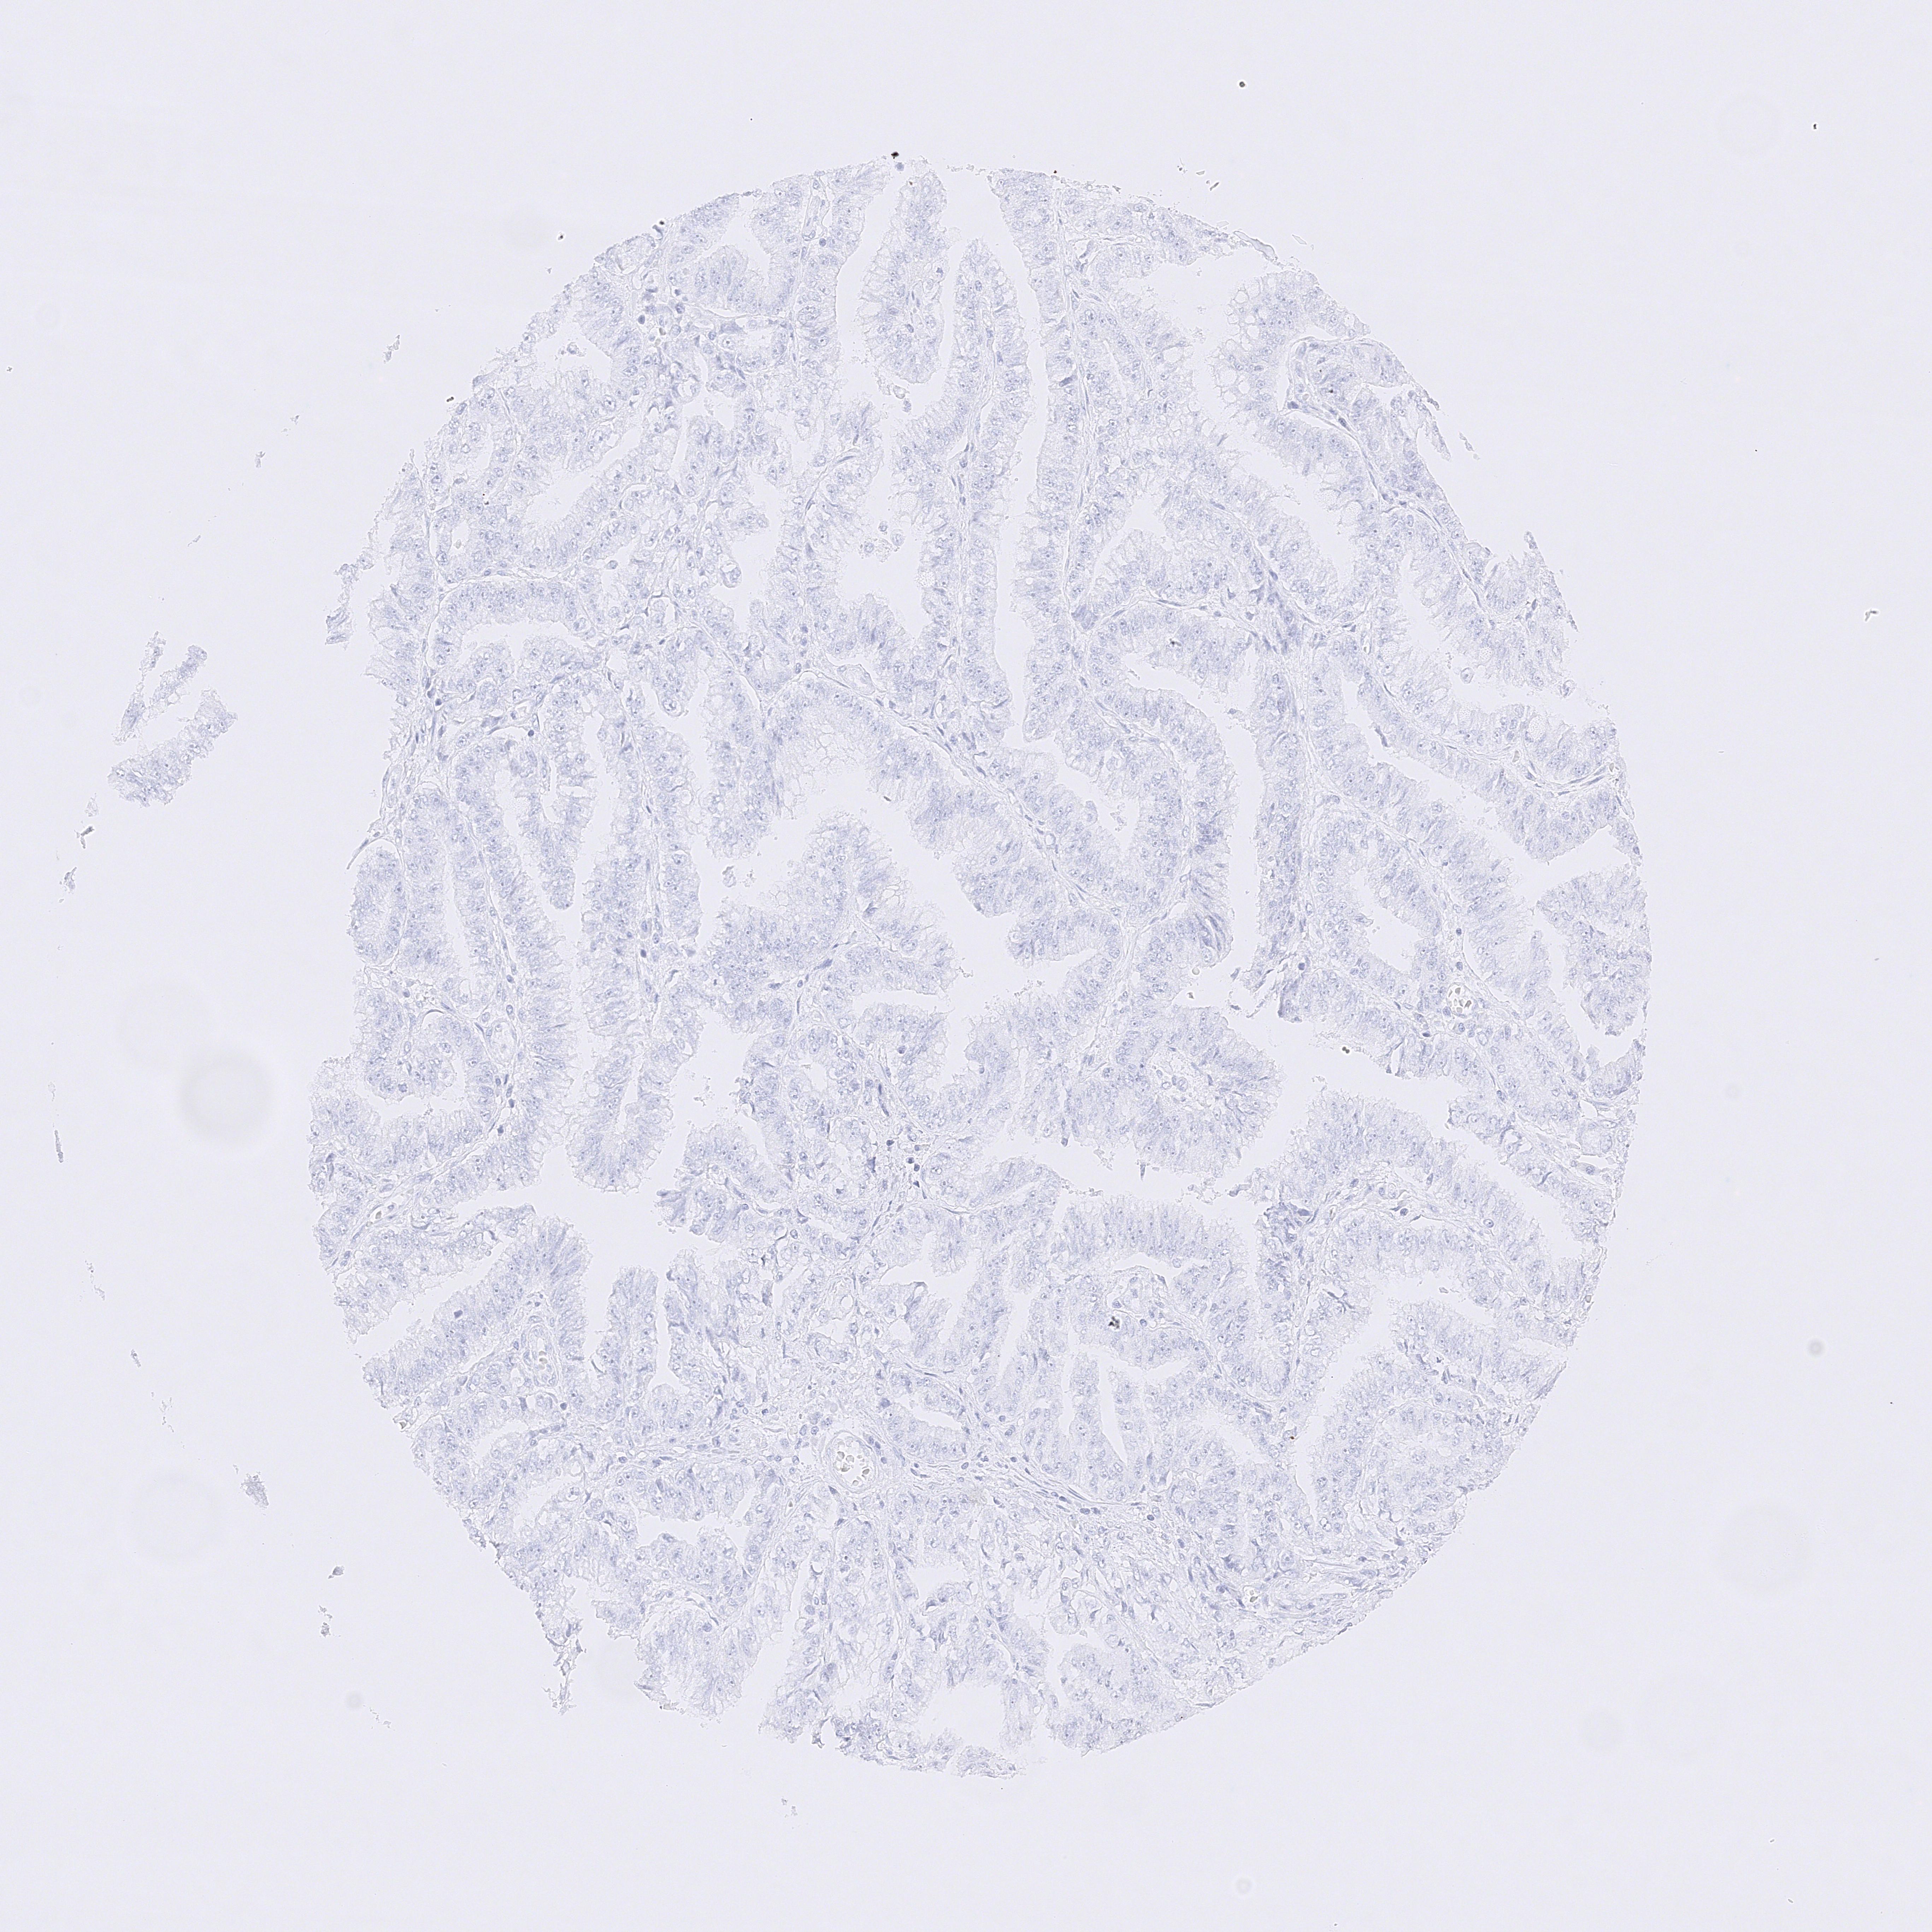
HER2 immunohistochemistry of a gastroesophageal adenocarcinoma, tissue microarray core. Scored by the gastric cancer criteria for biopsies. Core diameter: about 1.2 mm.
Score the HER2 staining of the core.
Score 0, which is negative.